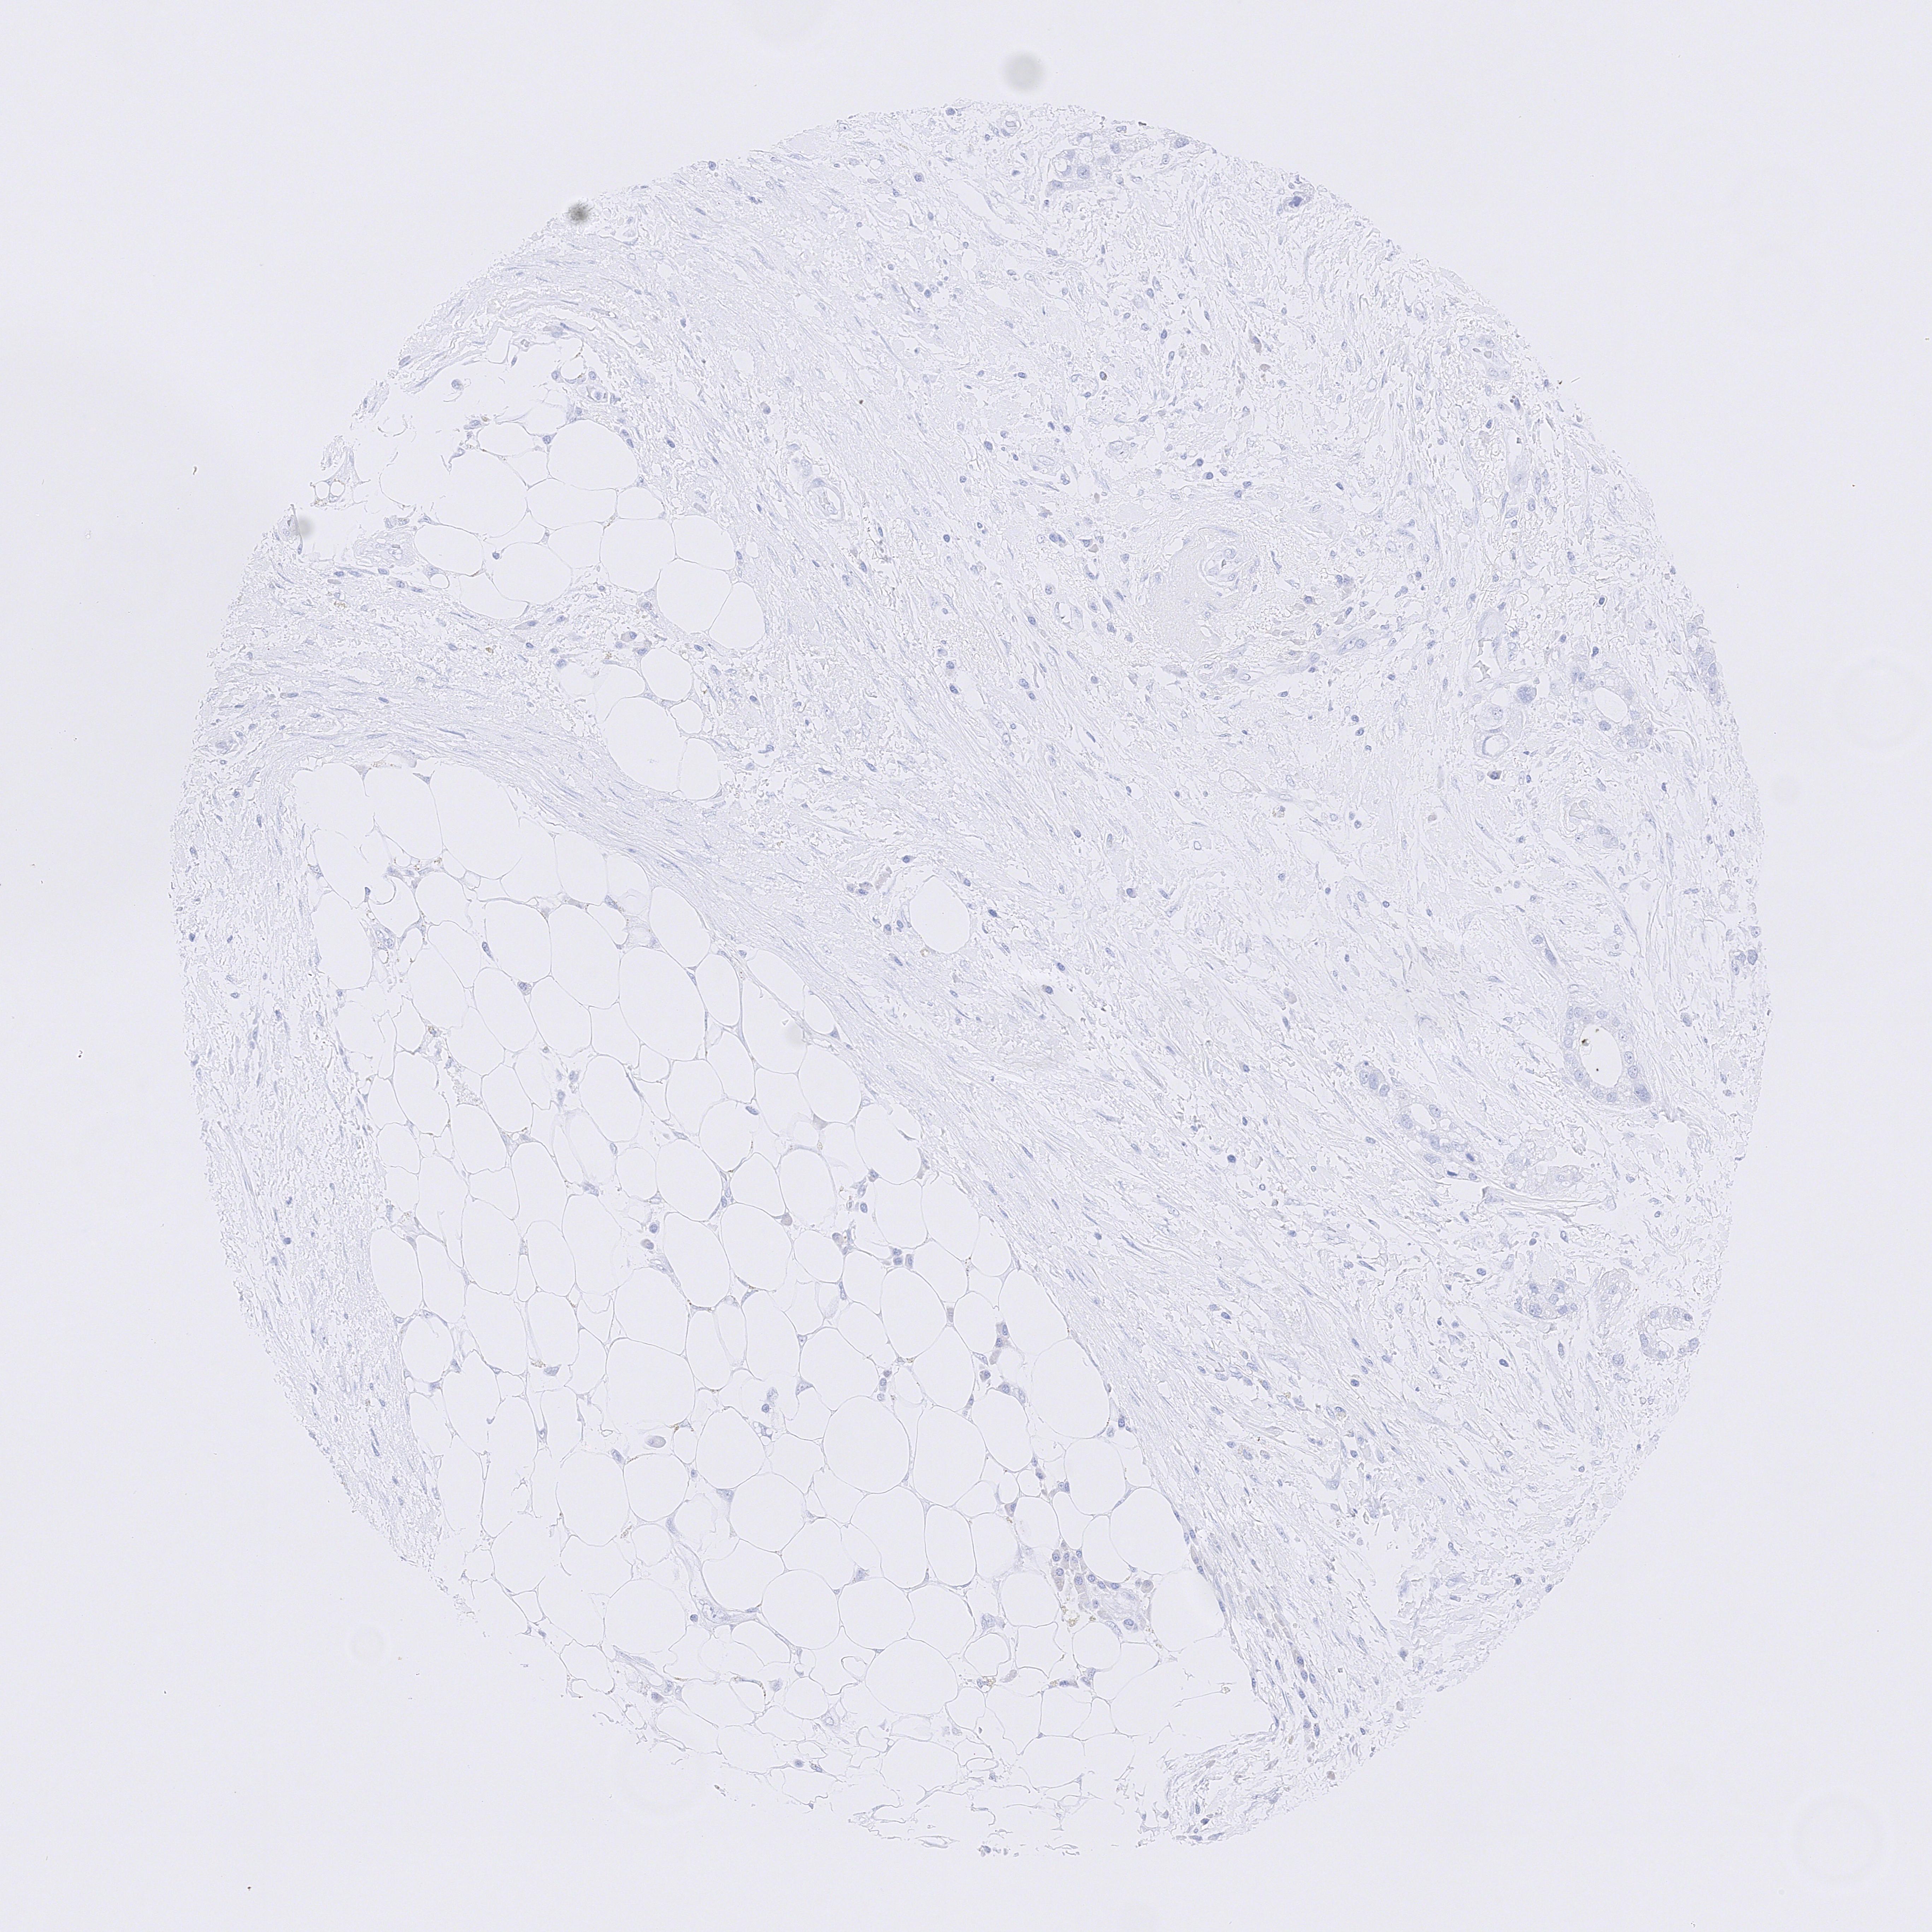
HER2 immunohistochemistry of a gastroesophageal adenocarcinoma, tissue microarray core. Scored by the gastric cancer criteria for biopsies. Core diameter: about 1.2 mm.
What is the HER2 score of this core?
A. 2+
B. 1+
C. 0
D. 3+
C. 0